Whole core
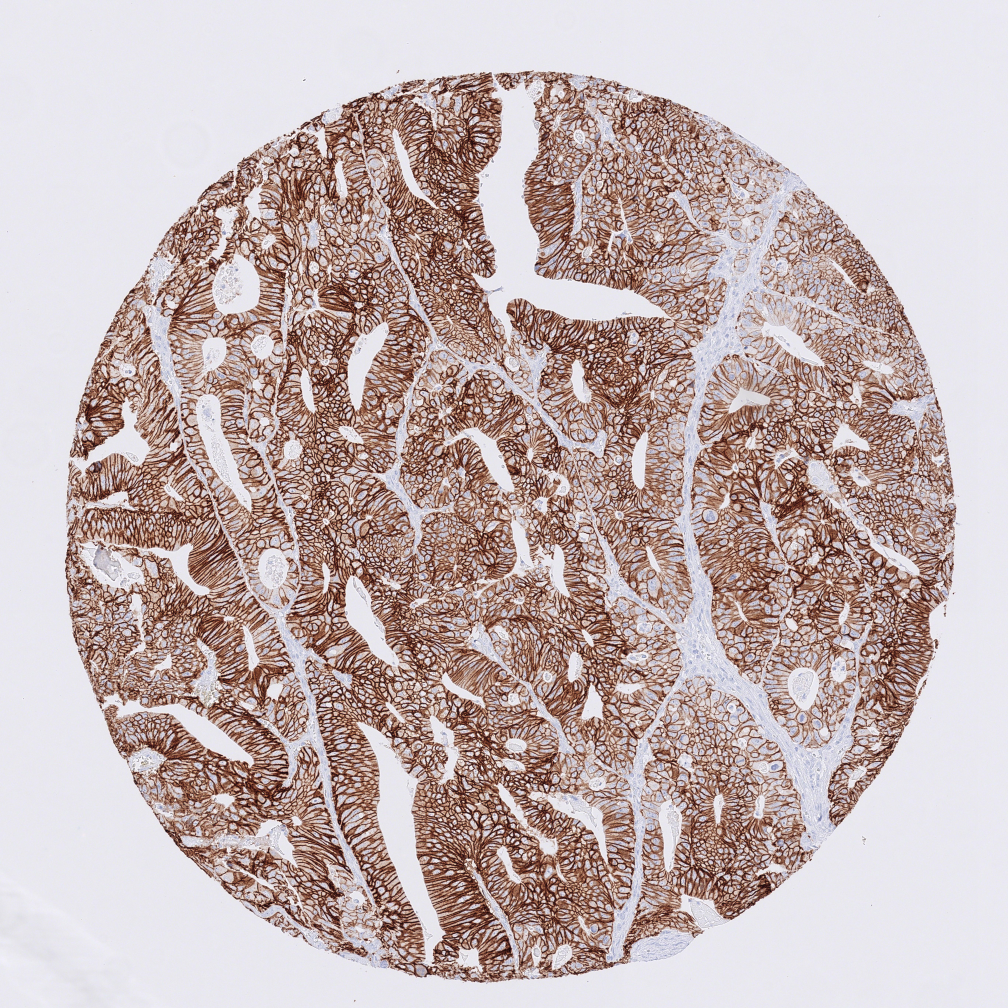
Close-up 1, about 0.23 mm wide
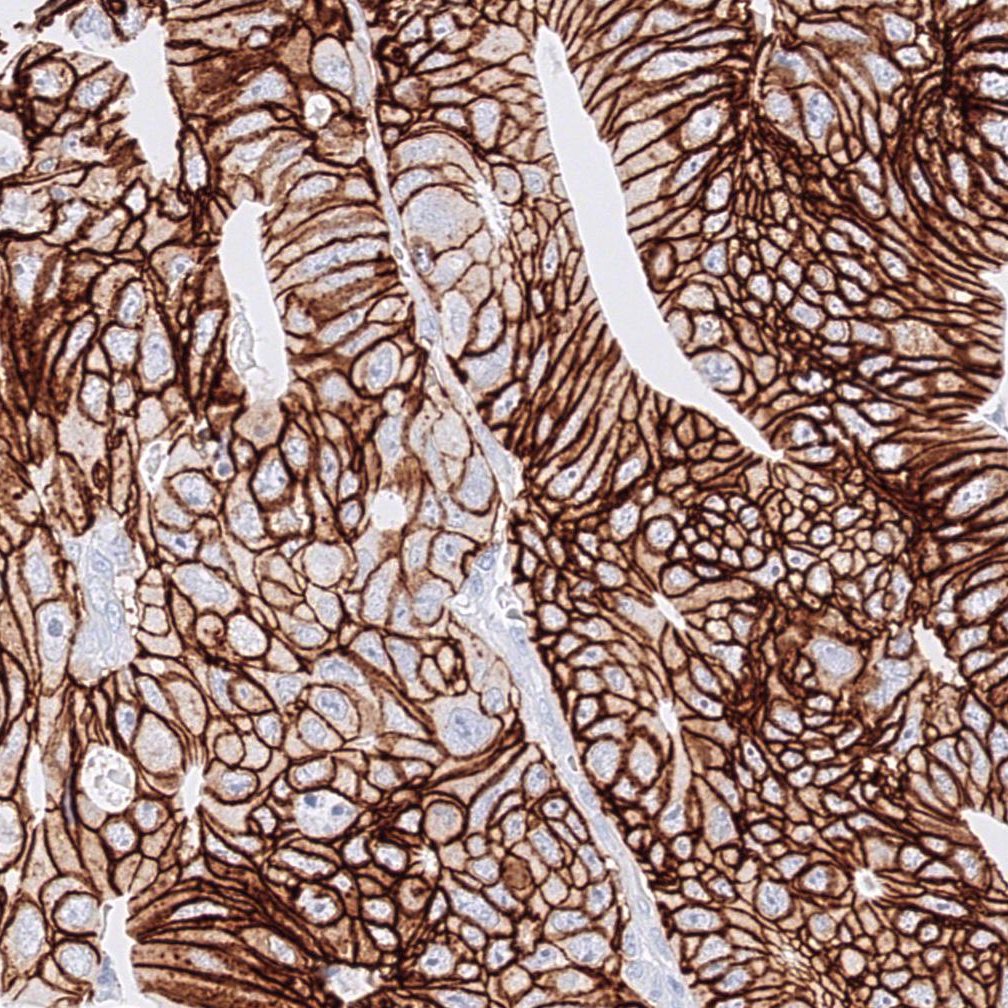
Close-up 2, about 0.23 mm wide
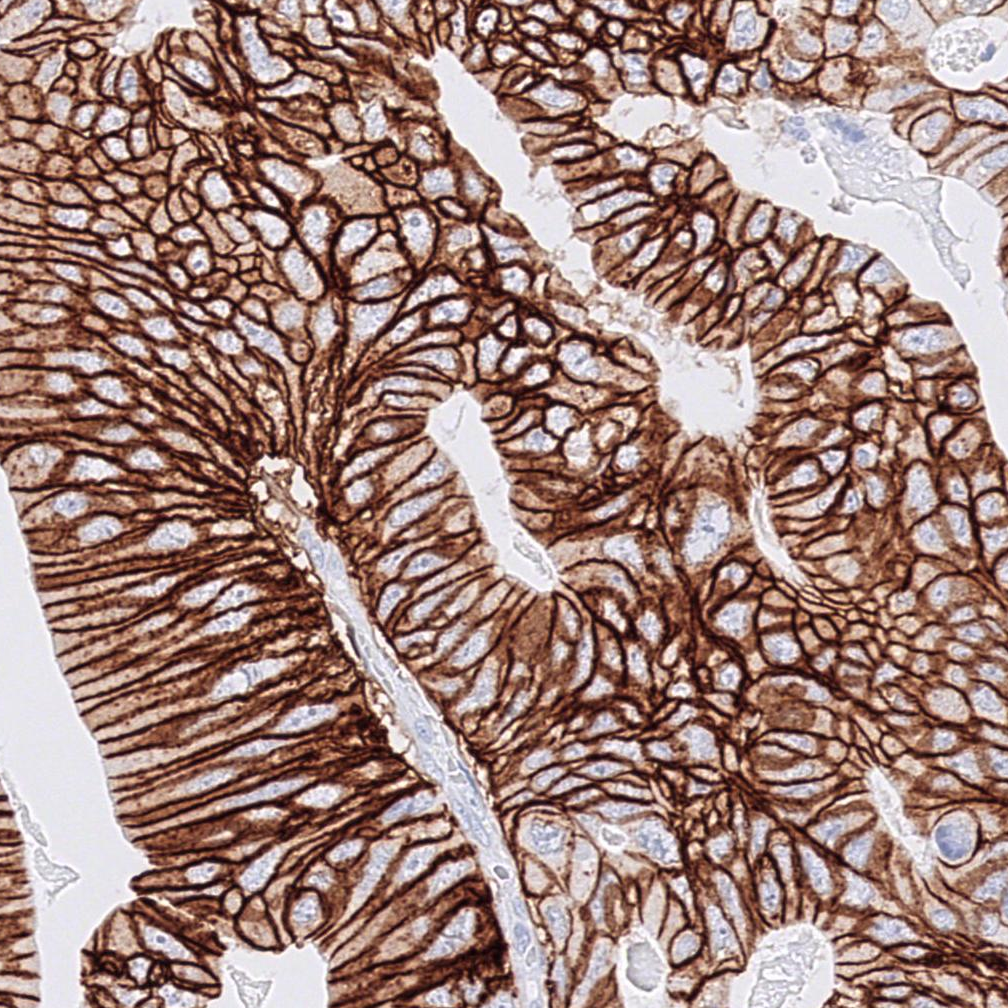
Gastroesophageal adenocarcinoma stained for HER2.
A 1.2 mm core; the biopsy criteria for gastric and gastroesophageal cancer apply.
Positive for HER2 by immunohistochemistry (score 3+).